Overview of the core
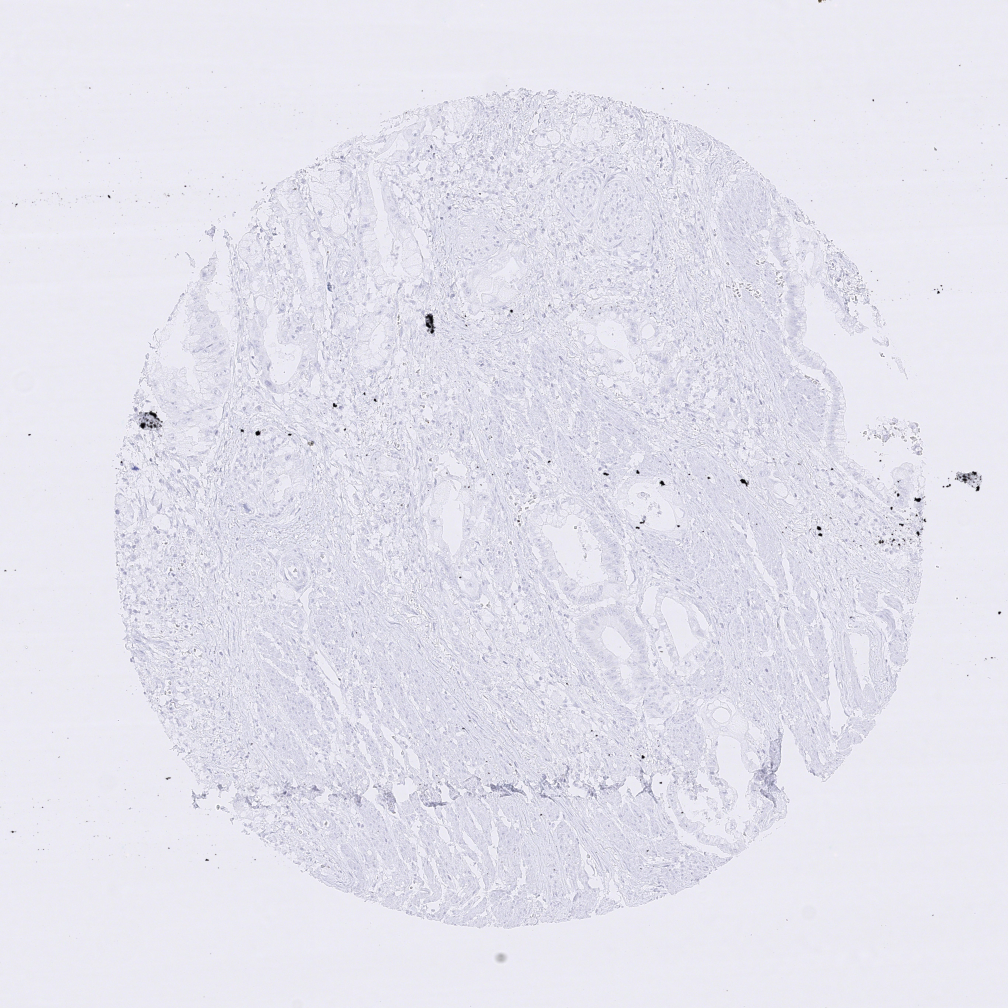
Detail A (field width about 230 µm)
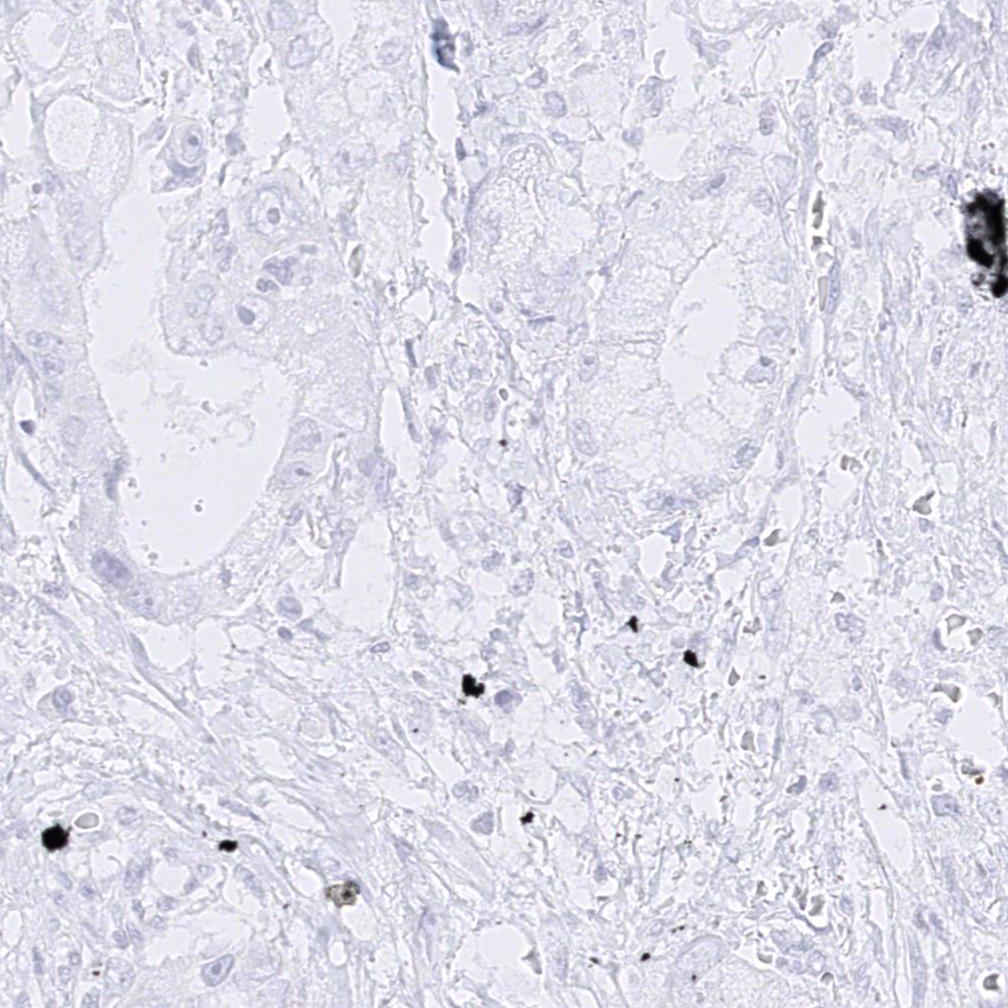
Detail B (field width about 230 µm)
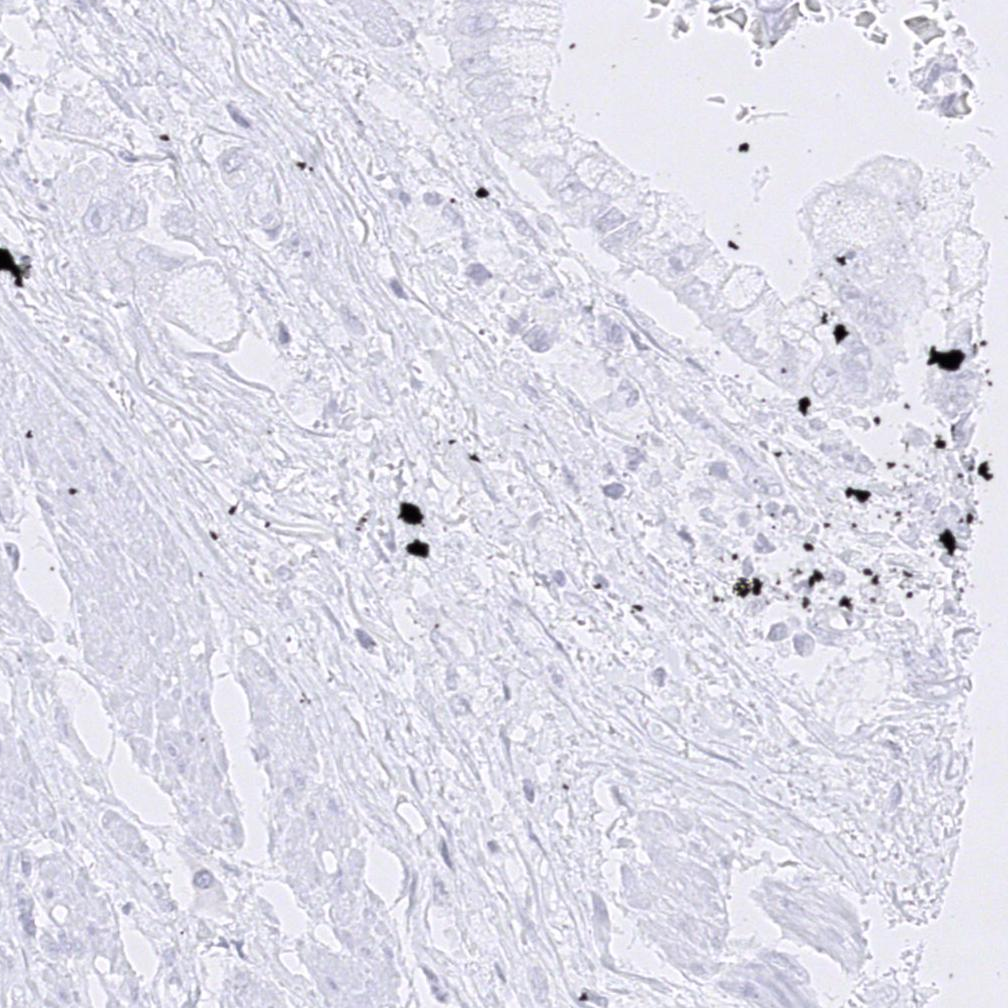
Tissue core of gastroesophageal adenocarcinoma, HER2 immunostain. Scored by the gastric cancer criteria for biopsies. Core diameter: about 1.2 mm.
HER2 score: 0
Interpretation: negative